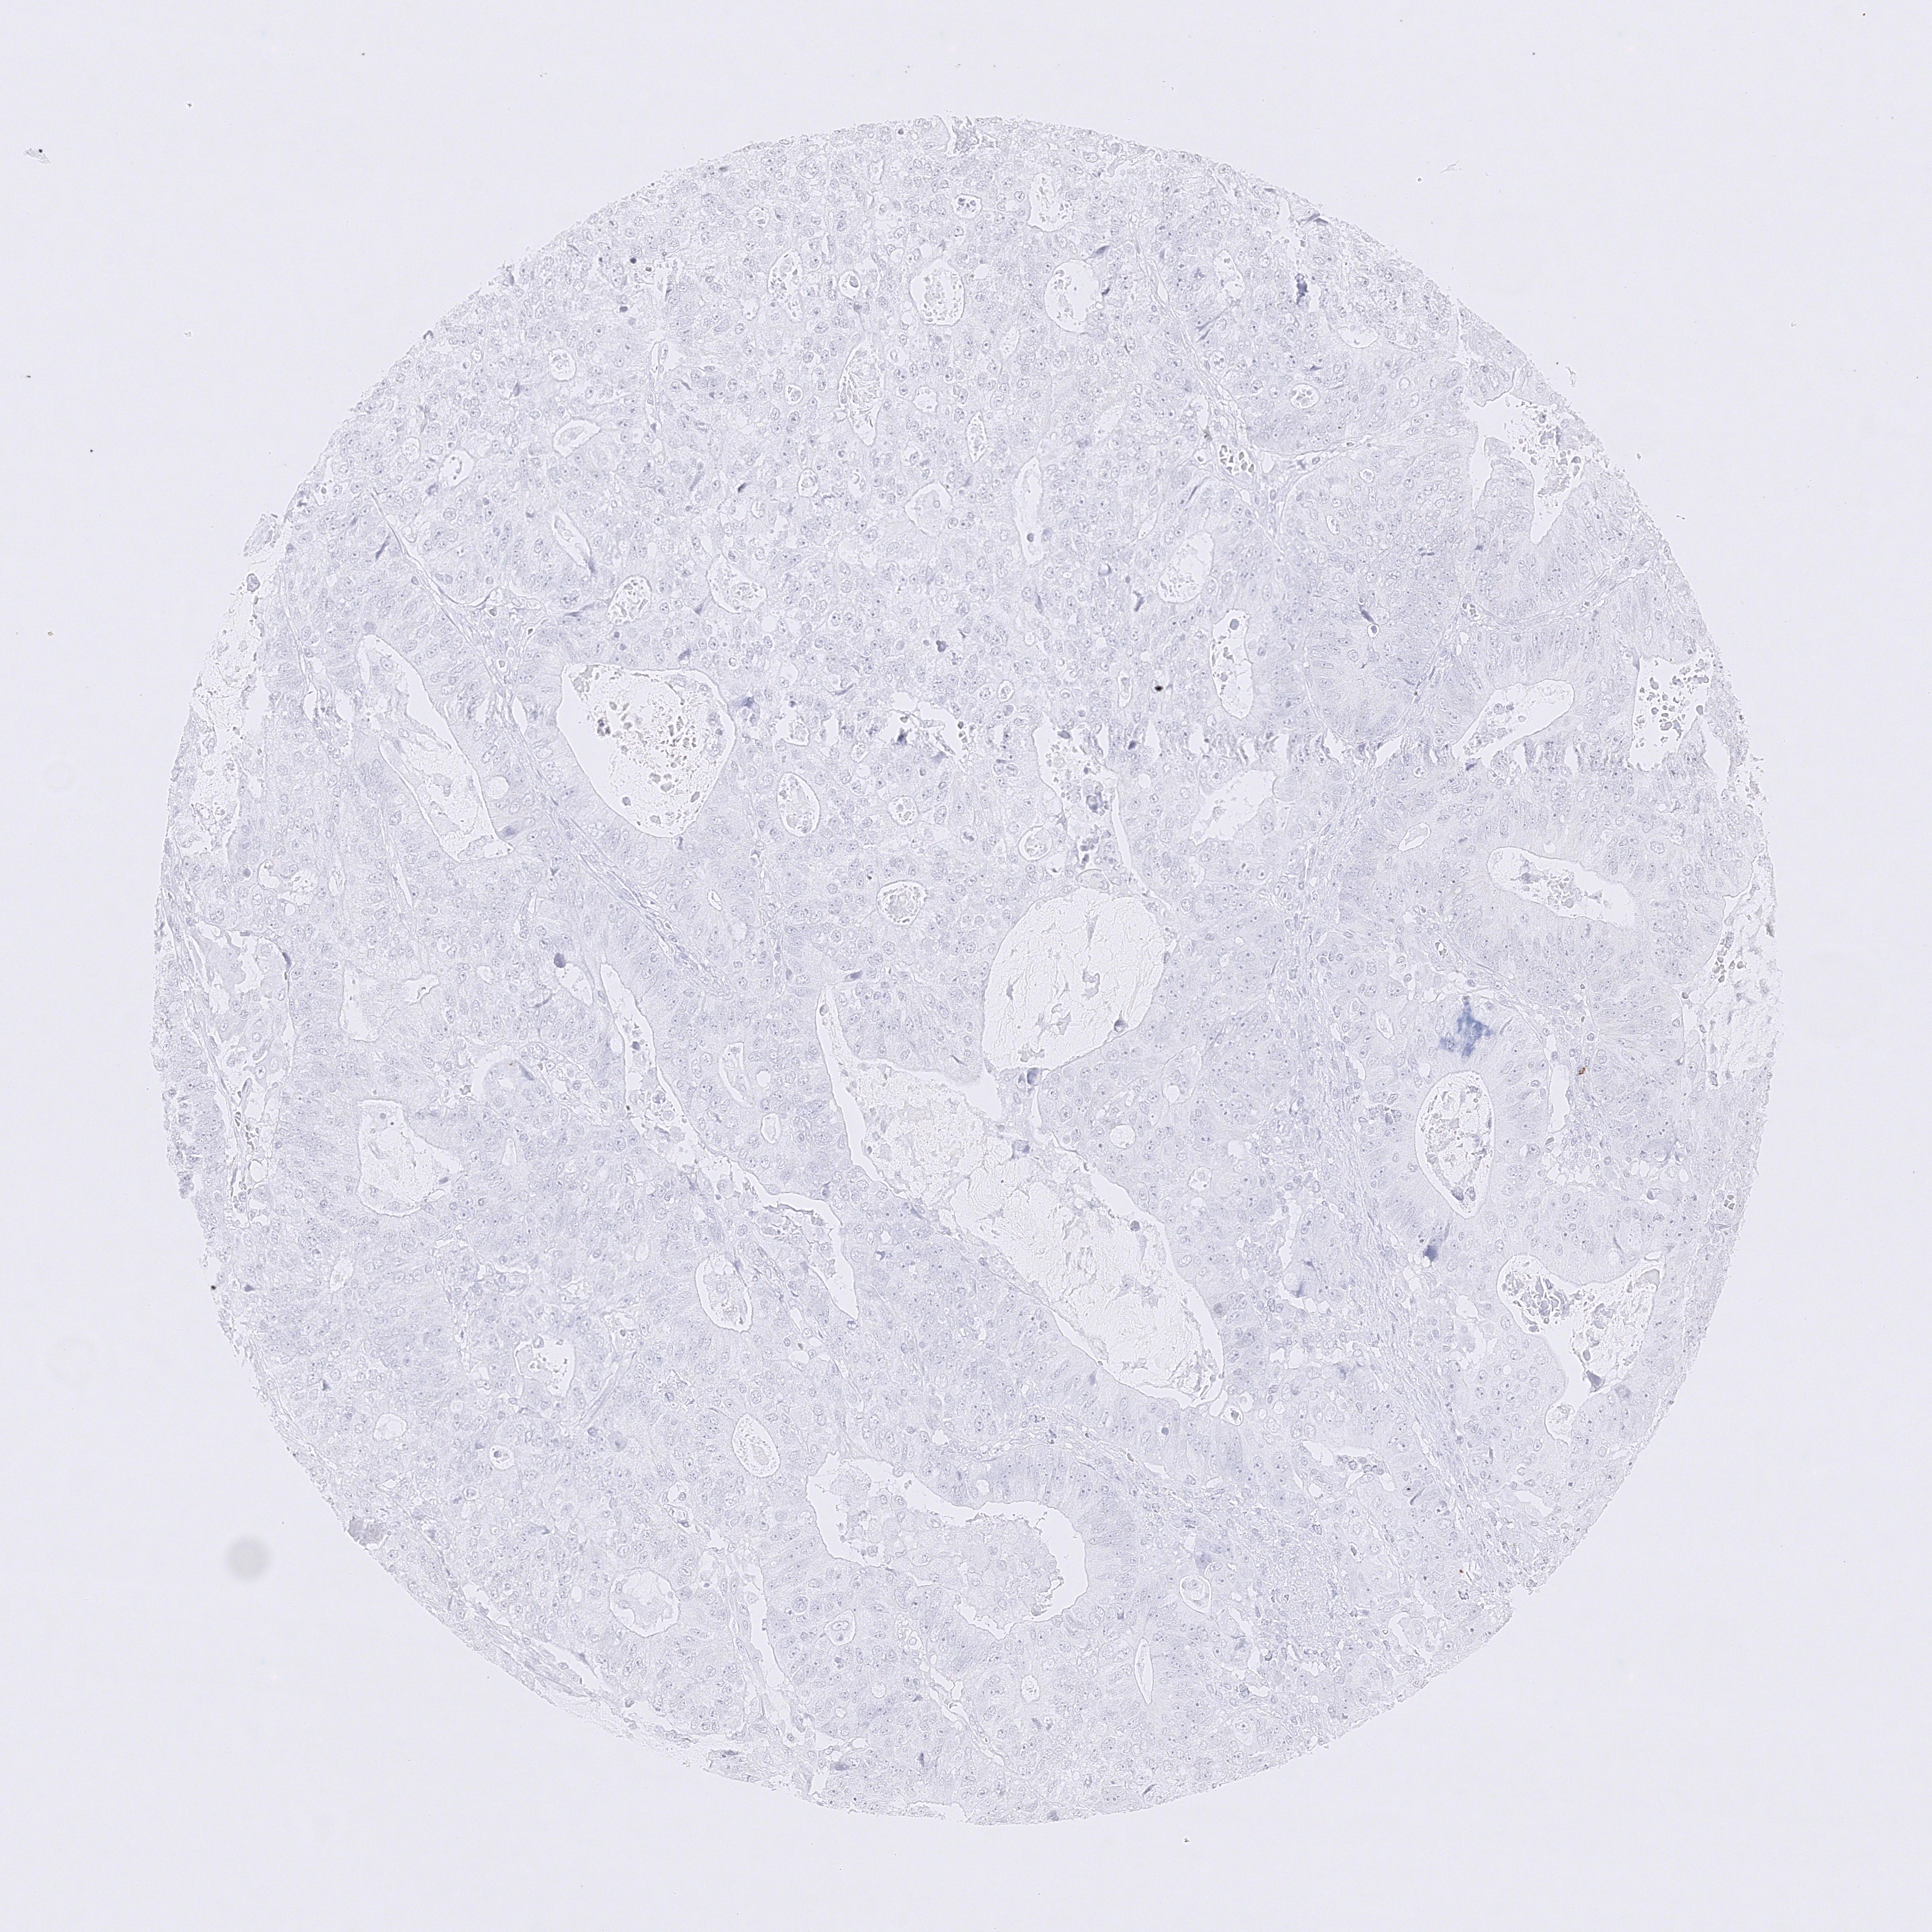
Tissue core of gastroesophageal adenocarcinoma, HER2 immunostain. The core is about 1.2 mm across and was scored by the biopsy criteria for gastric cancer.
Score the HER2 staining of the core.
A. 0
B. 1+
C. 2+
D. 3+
A. 0